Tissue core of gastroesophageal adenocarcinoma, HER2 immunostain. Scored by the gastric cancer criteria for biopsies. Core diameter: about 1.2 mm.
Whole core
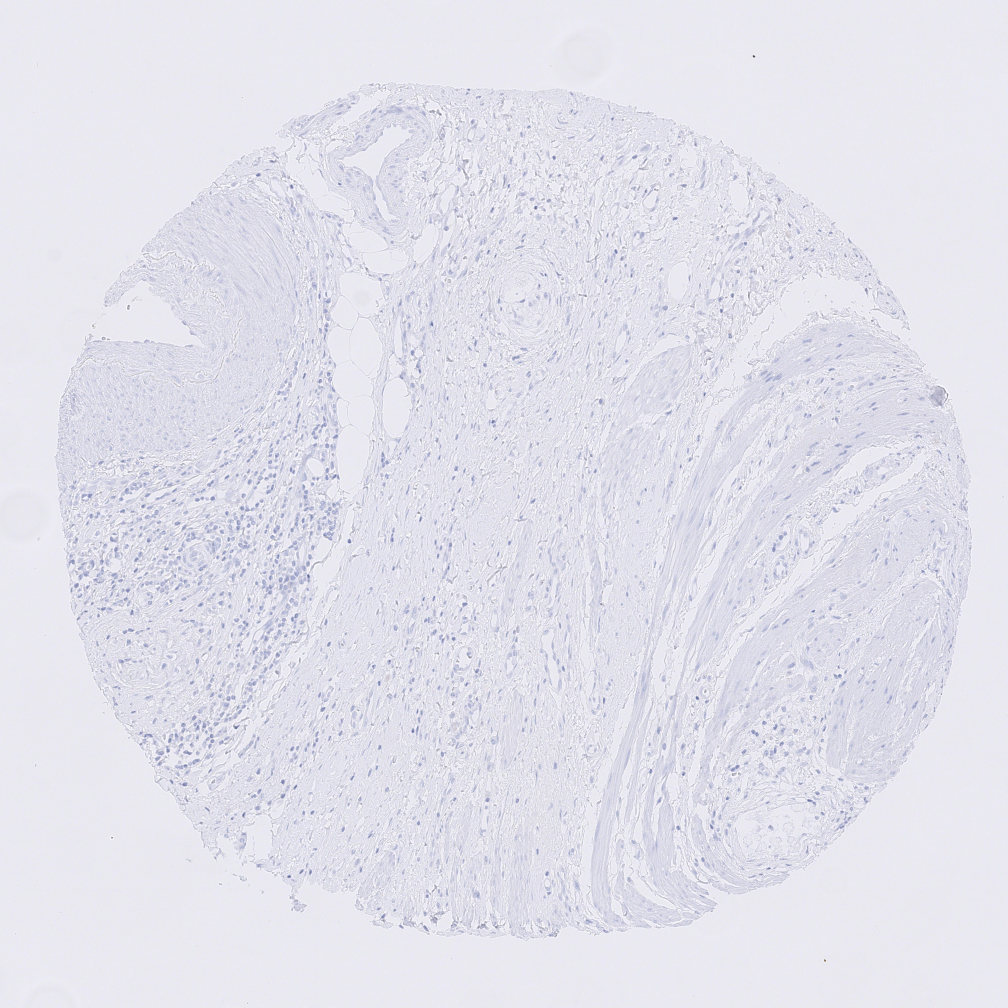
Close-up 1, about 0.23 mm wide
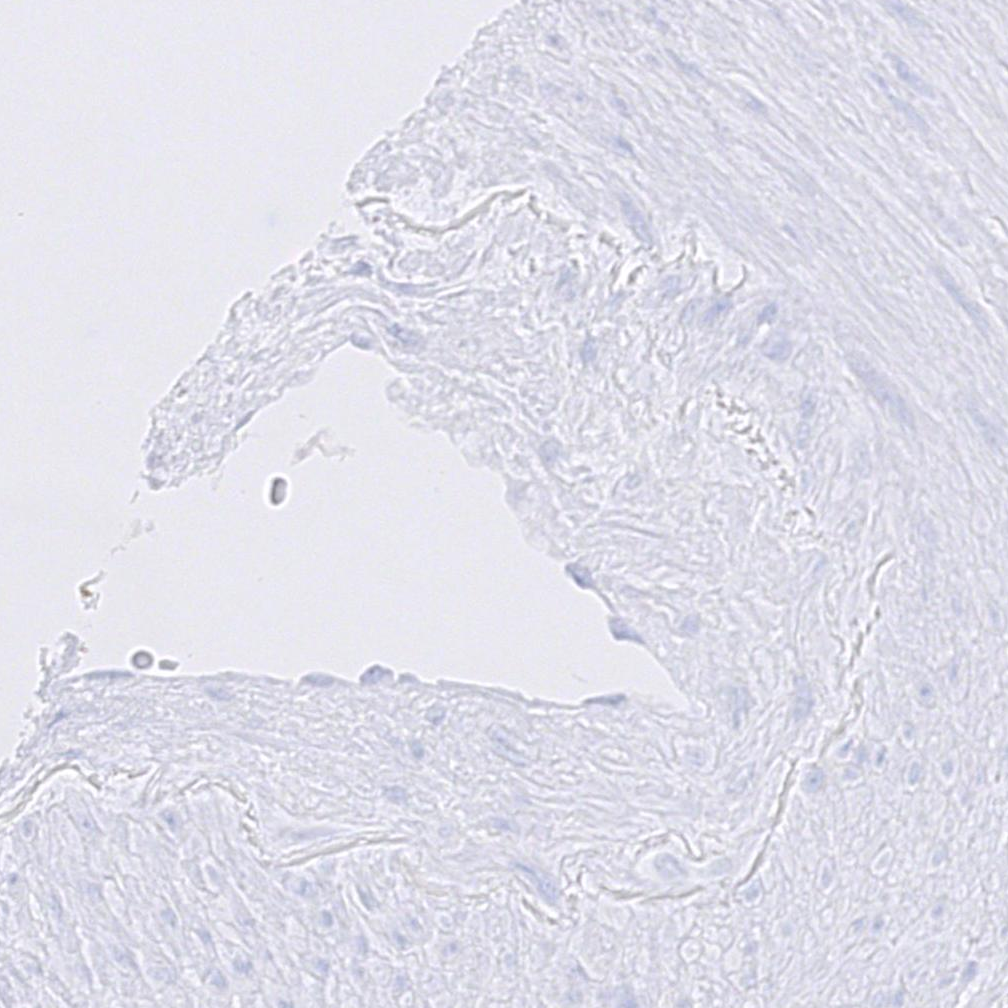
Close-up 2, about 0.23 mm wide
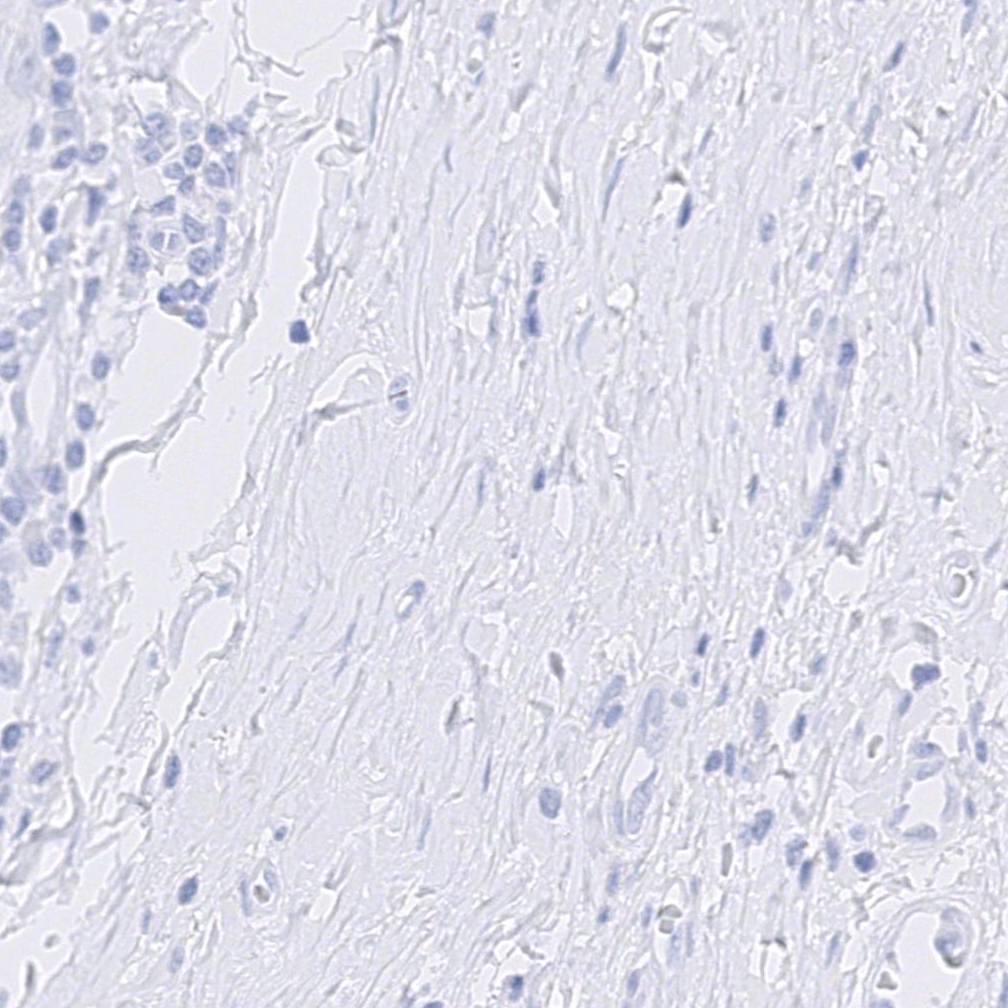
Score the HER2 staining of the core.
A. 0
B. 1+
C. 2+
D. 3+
A. 0